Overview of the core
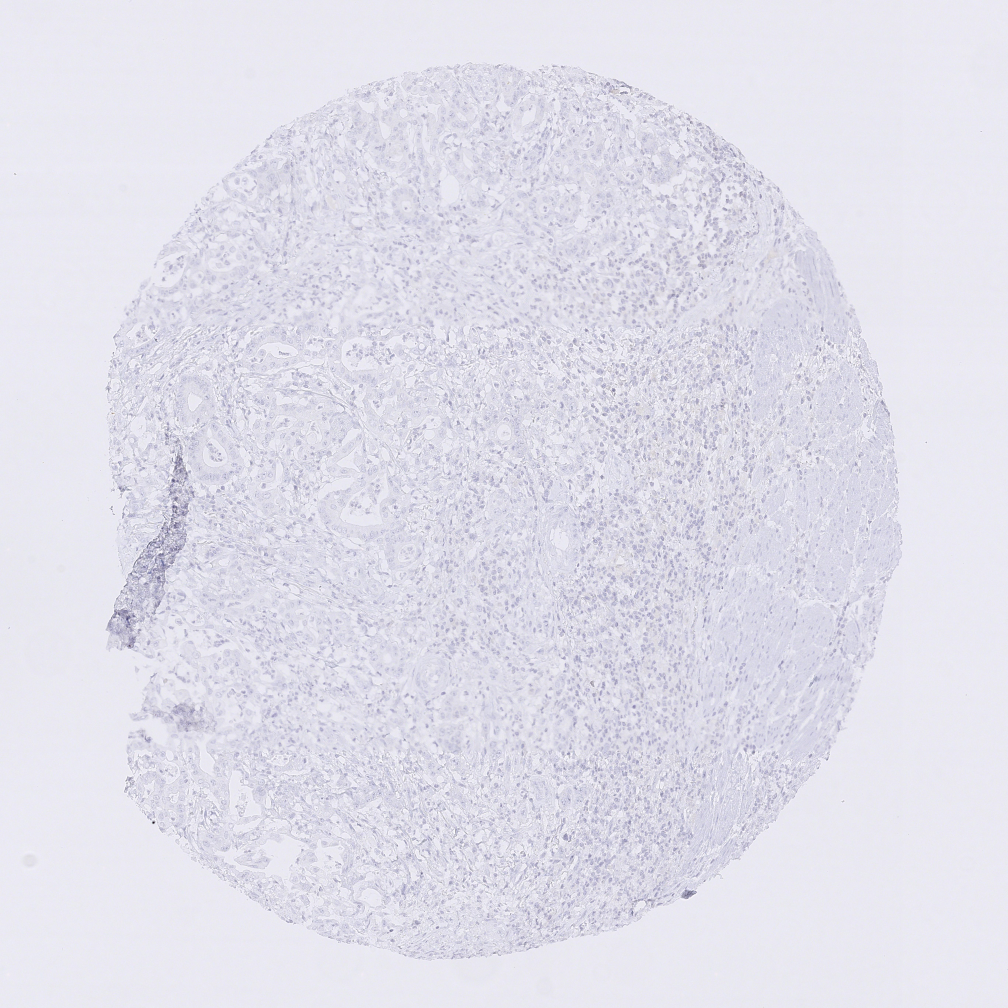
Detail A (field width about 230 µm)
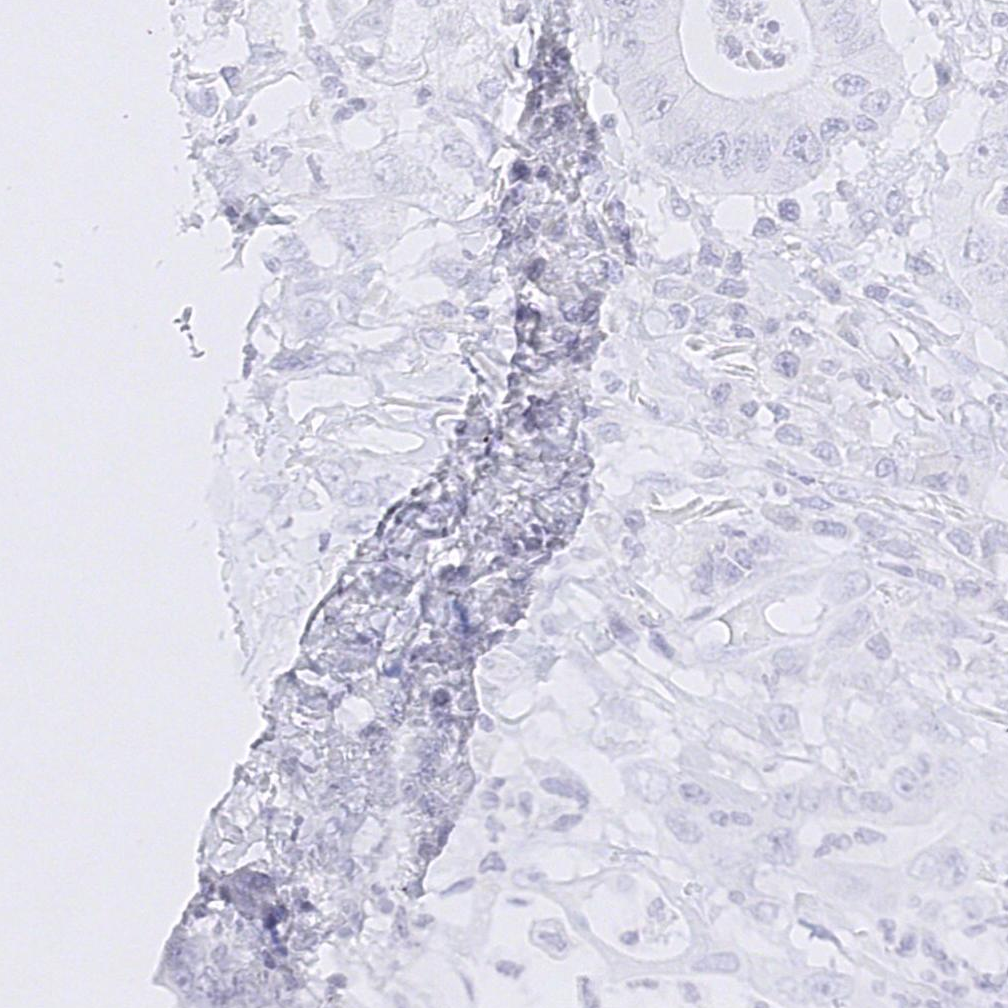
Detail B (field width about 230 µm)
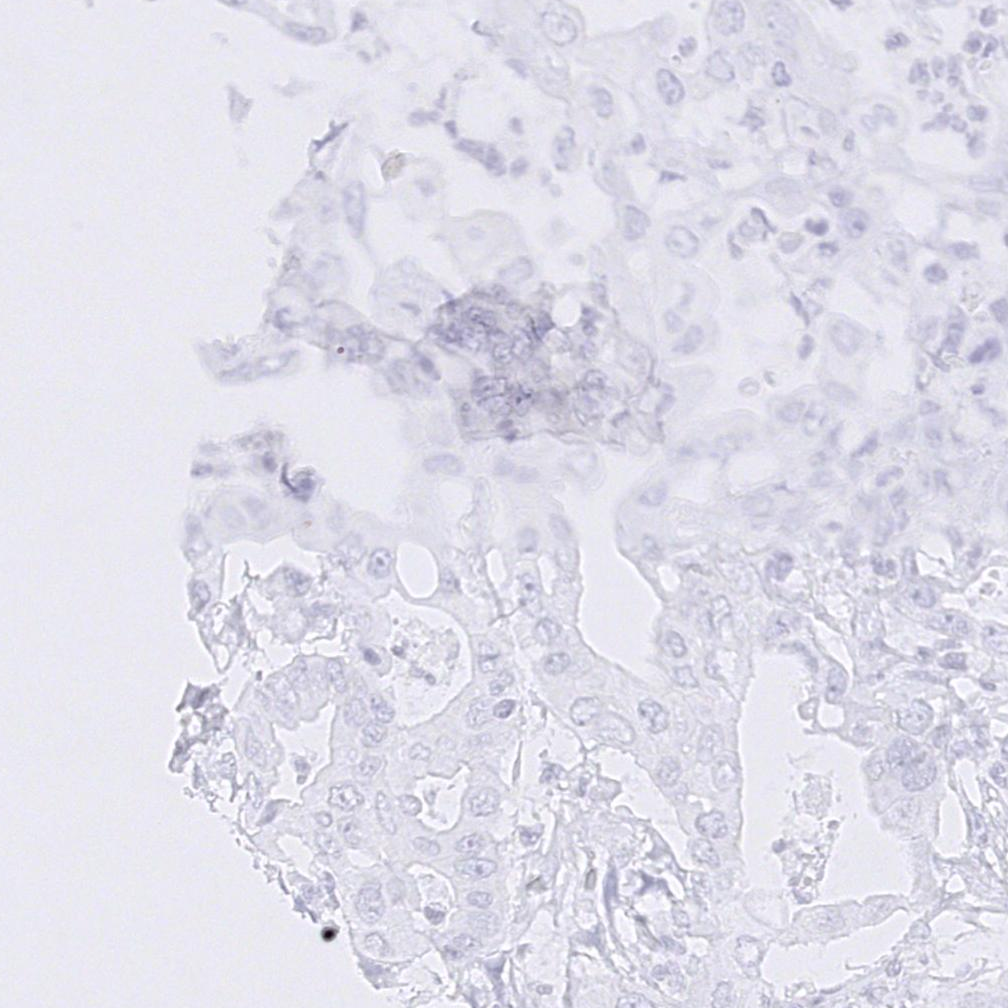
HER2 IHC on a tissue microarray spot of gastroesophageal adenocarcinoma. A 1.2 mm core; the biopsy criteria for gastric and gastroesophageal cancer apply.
{"her2_score": "0", "interpretation": "negative"}